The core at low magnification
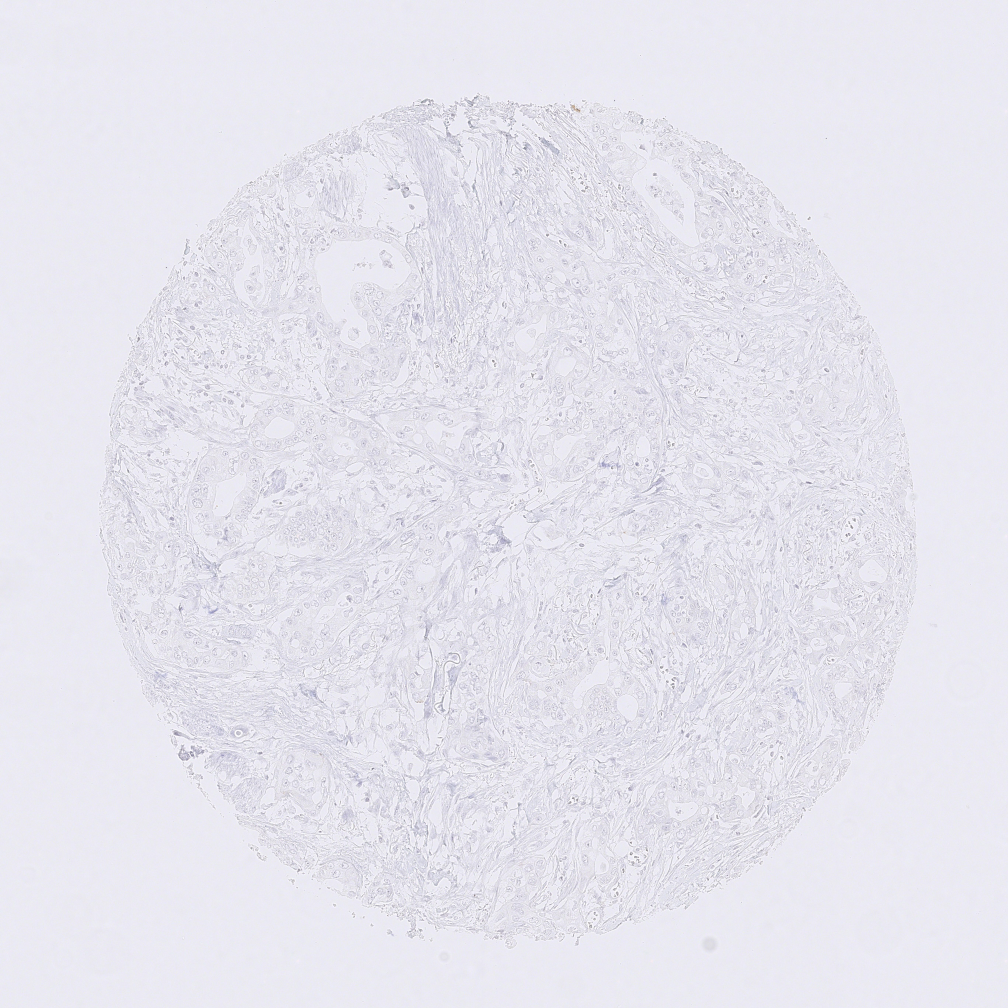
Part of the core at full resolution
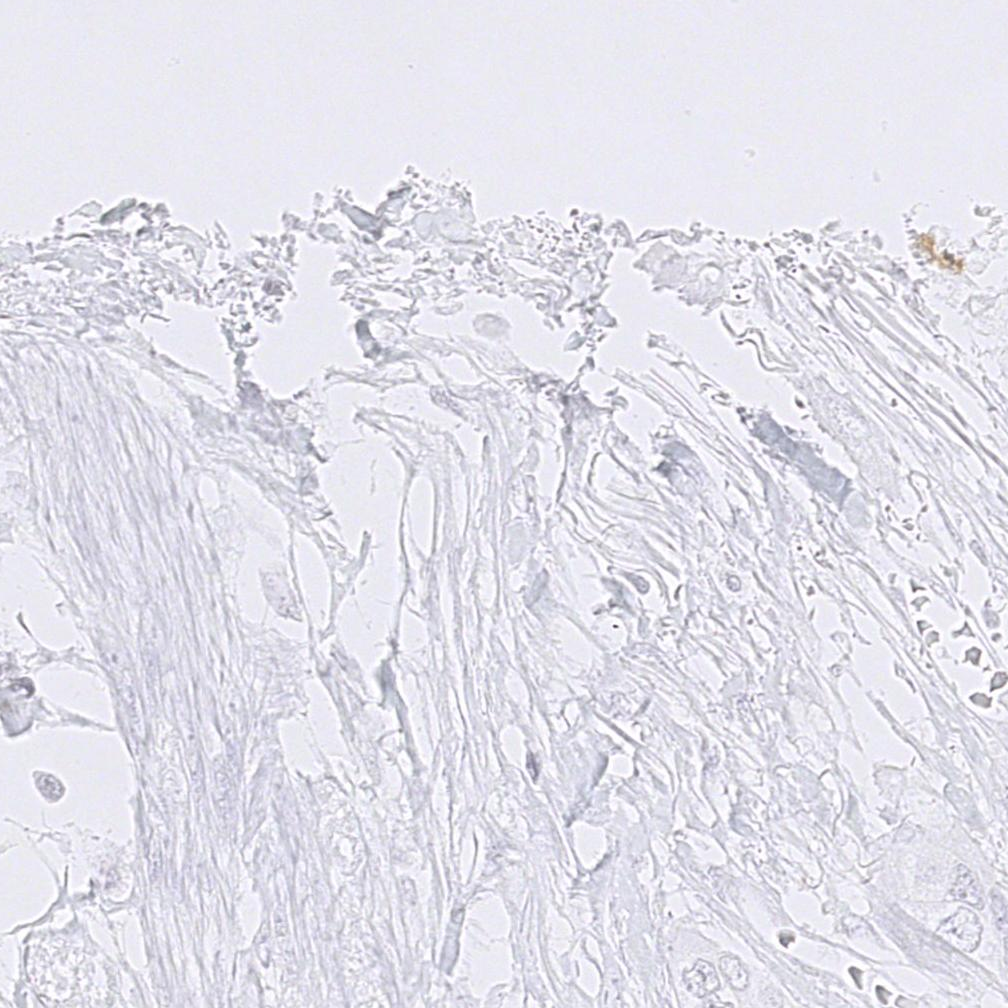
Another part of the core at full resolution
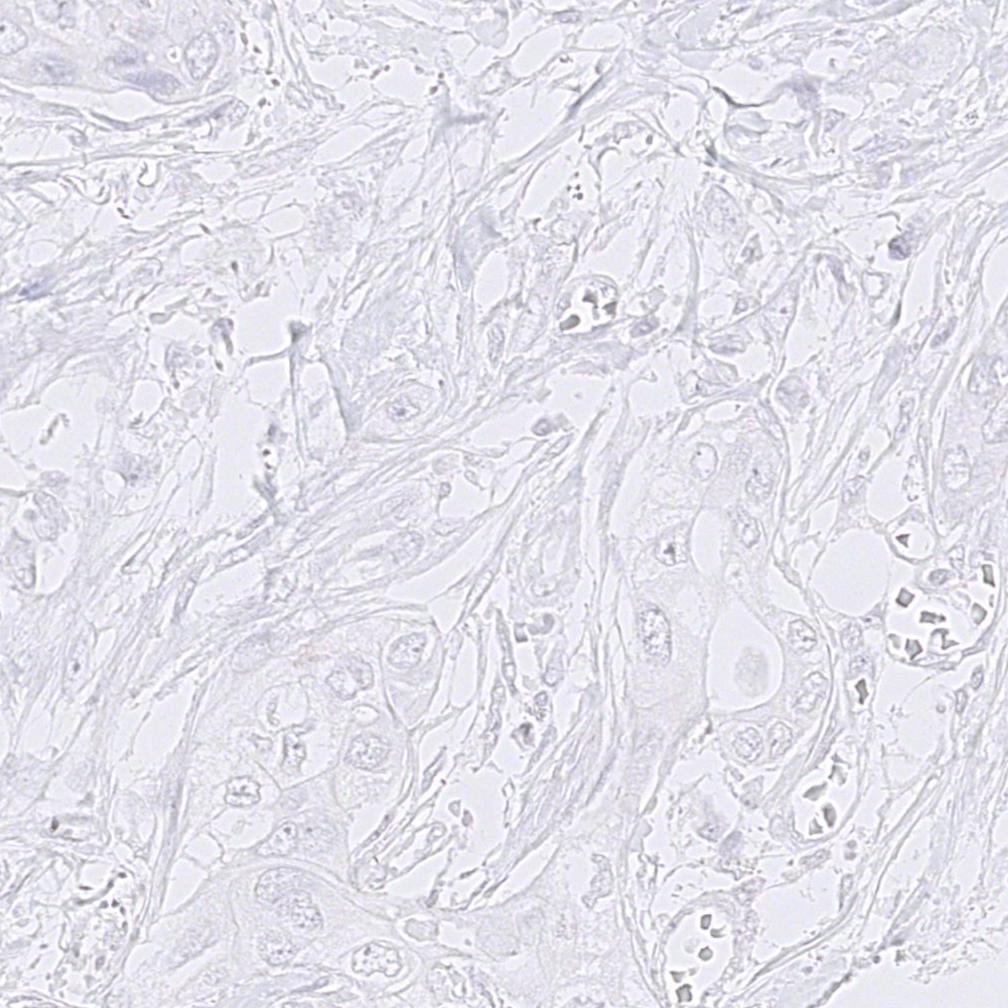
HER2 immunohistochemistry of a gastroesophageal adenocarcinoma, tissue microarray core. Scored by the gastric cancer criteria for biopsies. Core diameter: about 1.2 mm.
IHC score: 0
Interpretation: negative